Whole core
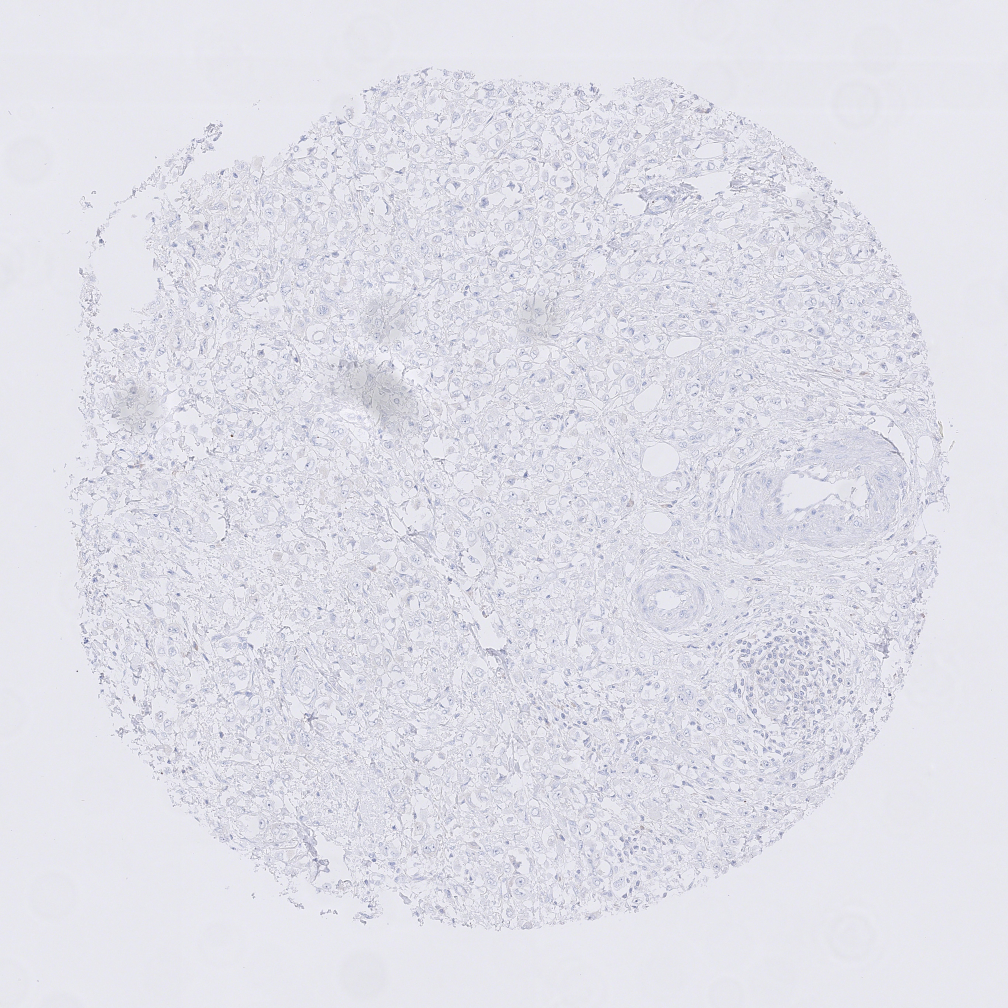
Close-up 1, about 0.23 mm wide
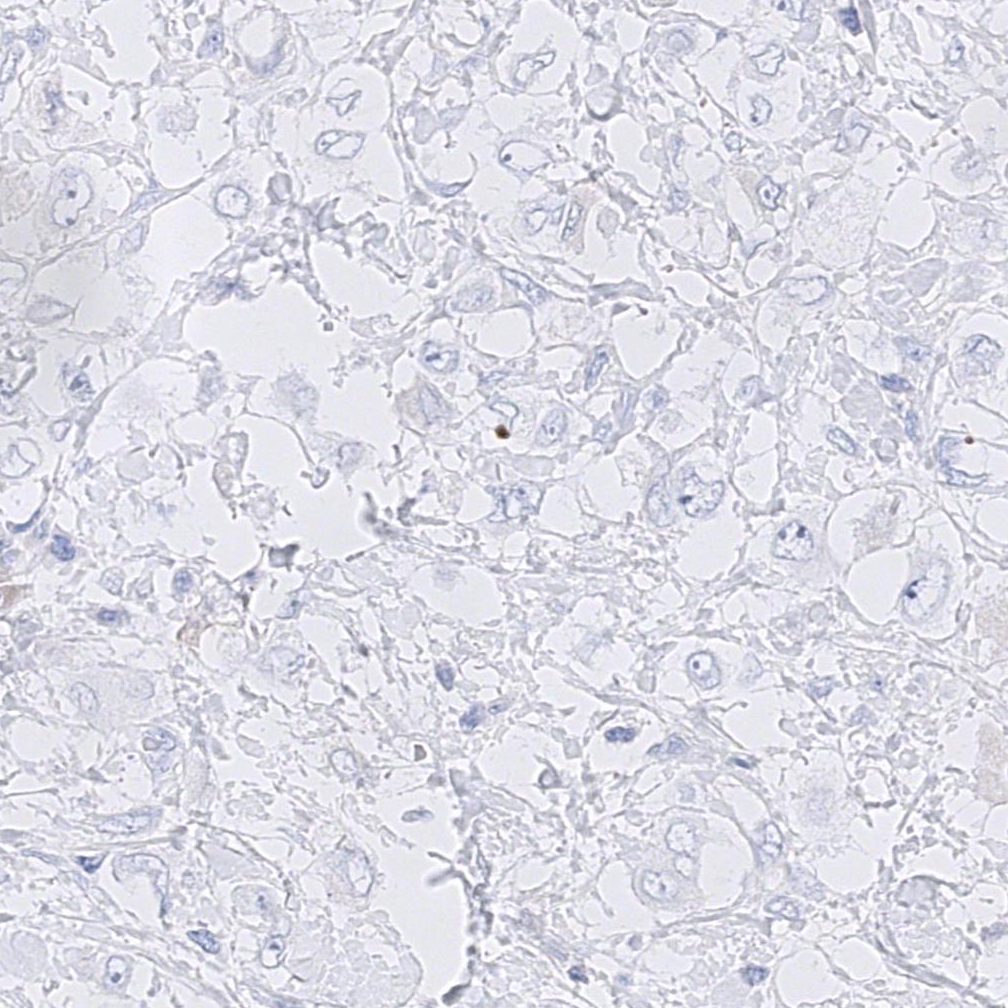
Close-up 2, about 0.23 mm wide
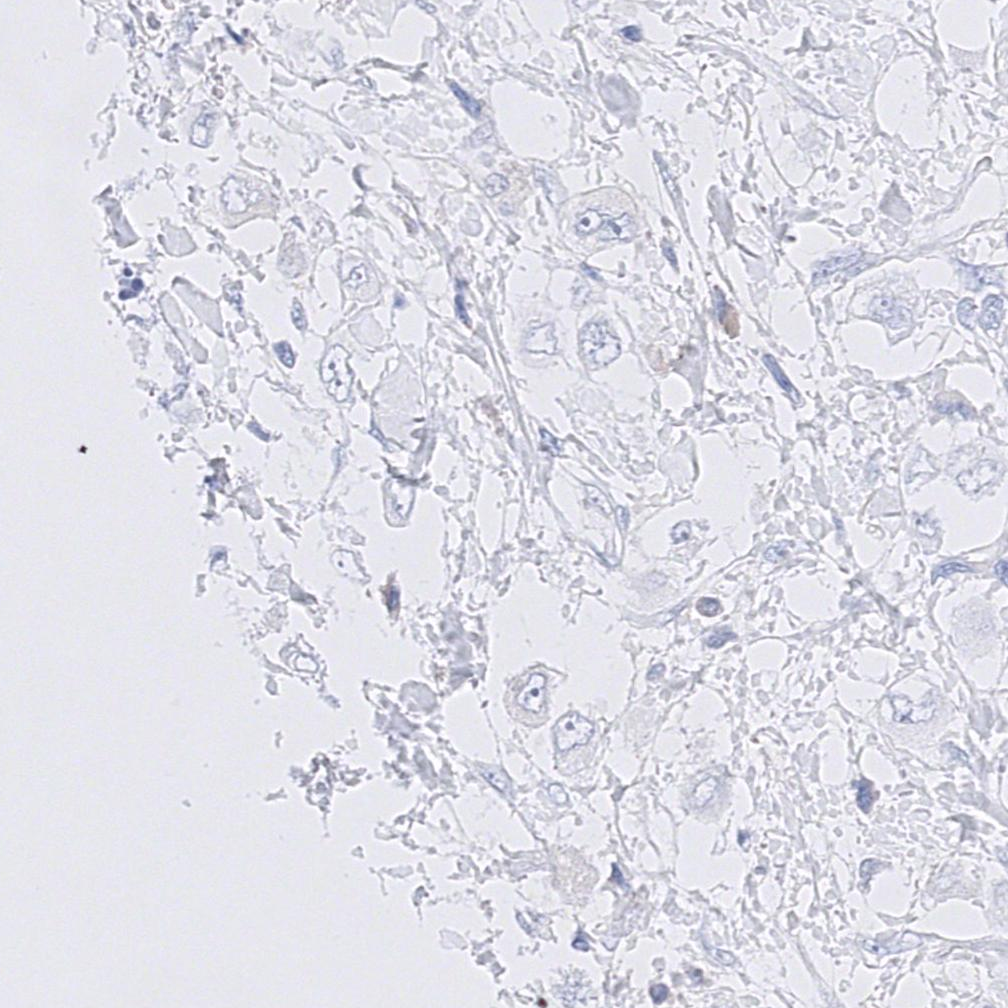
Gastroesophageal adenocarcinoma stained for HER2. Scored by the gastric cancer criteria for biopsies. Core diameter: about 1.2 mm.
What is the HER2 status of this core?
The core is HER2-negative.